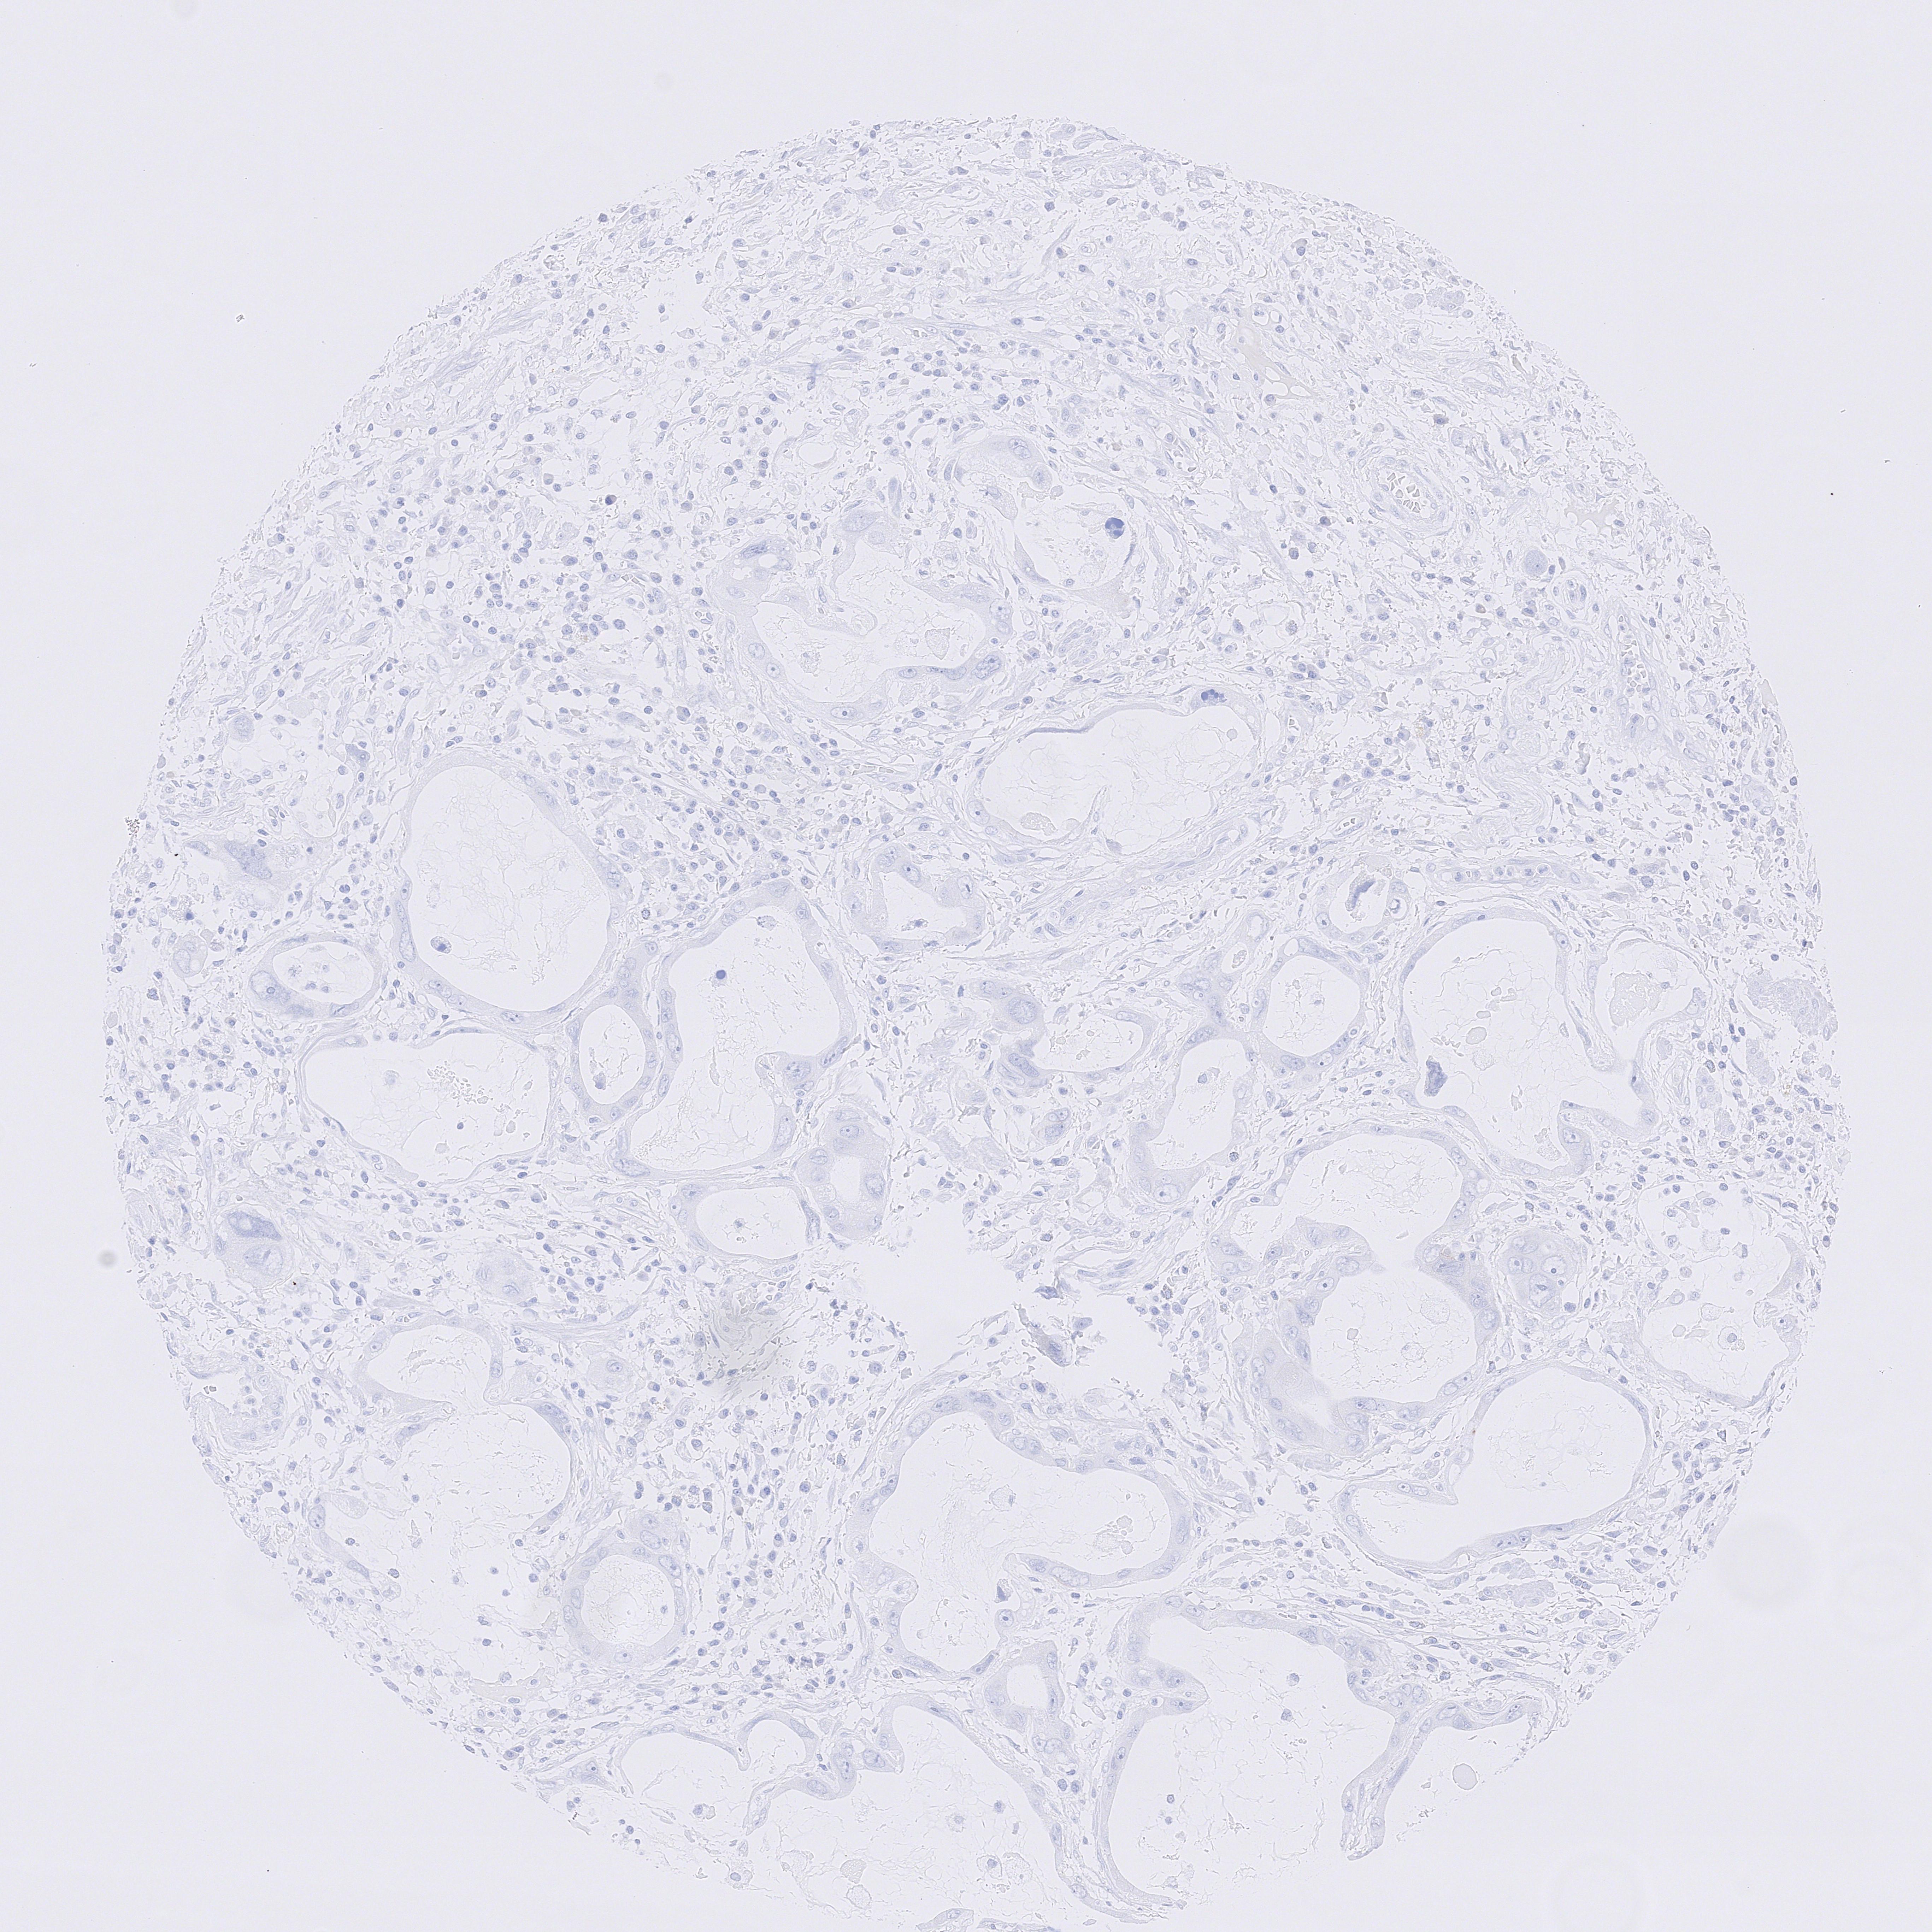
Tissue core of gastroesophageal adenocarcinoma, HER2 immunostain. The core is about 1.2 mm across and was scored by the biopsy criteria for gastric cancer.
{"her2_score": "0", "interpretation": "negative"}